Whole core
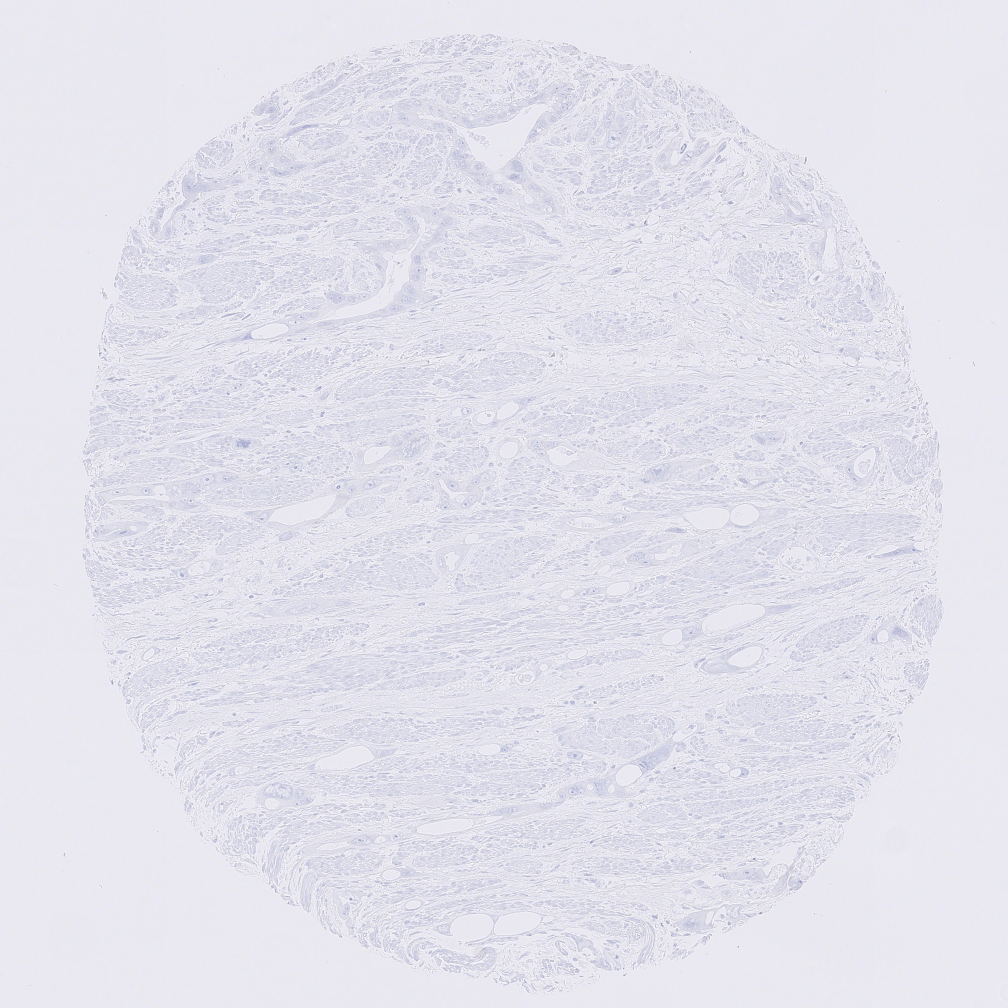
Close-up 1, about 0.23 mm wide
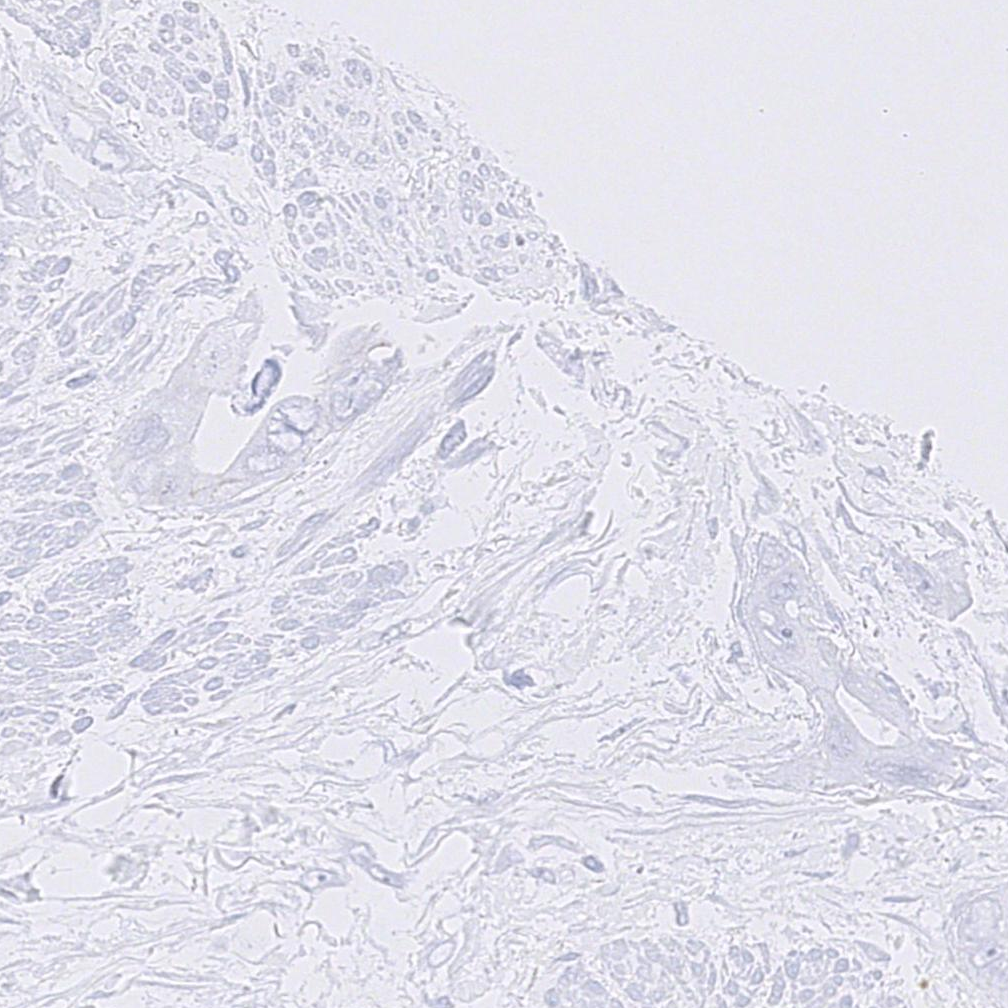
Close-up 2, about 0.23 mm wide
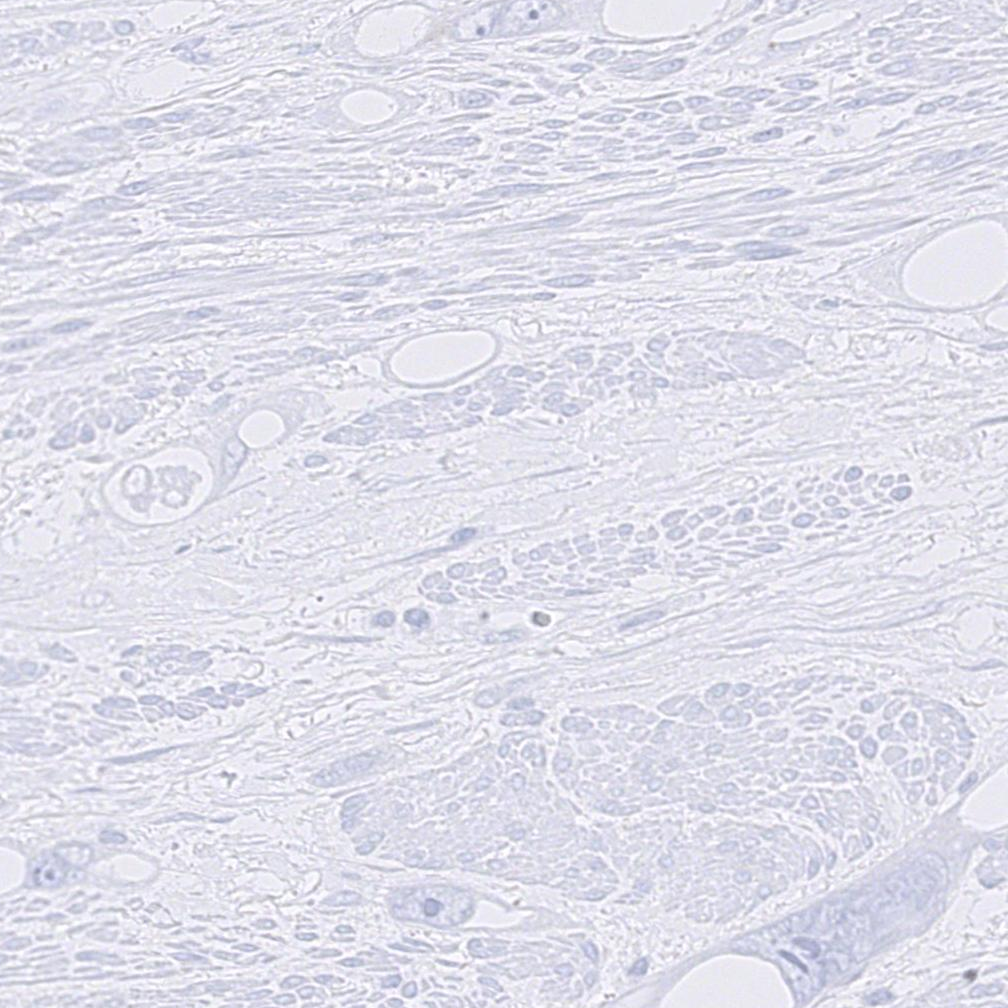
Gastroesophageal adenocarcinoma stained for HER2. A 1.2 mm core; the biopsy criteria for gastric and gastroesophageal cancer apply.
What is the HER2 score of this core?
IHC score: 0 (negative).